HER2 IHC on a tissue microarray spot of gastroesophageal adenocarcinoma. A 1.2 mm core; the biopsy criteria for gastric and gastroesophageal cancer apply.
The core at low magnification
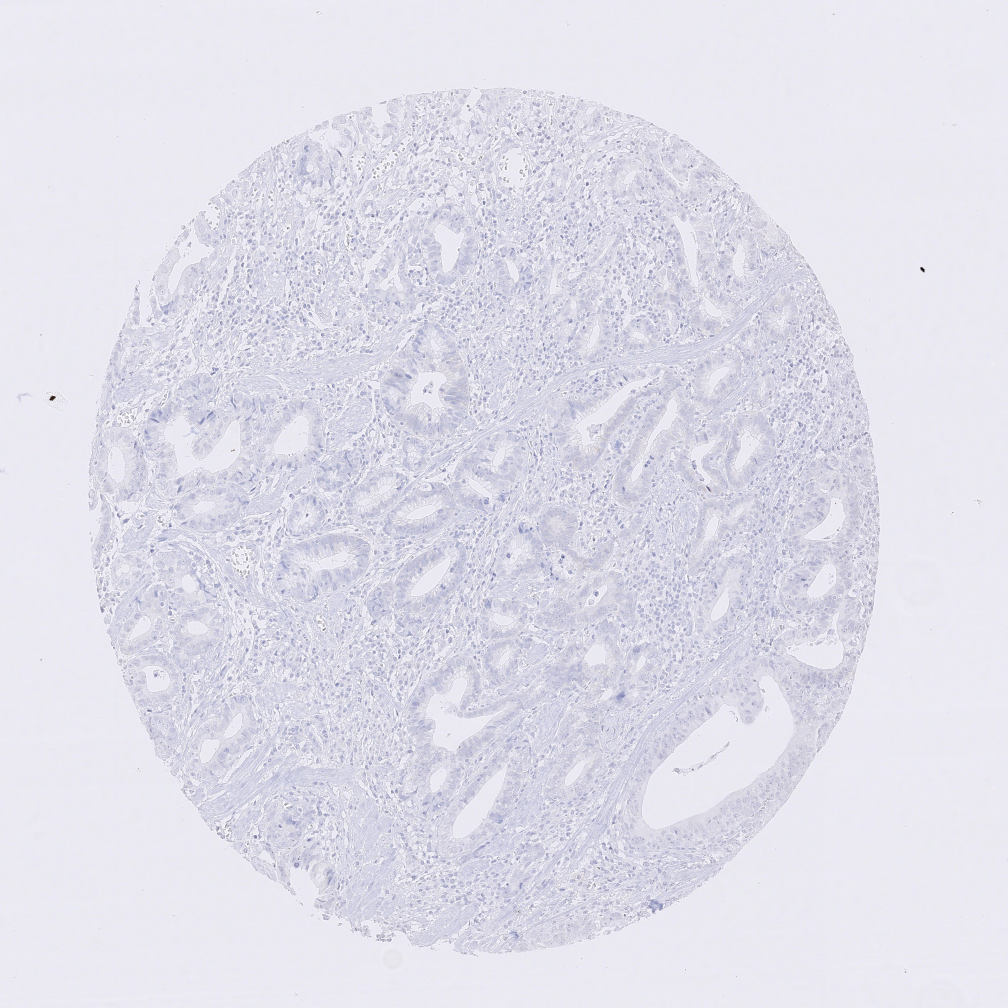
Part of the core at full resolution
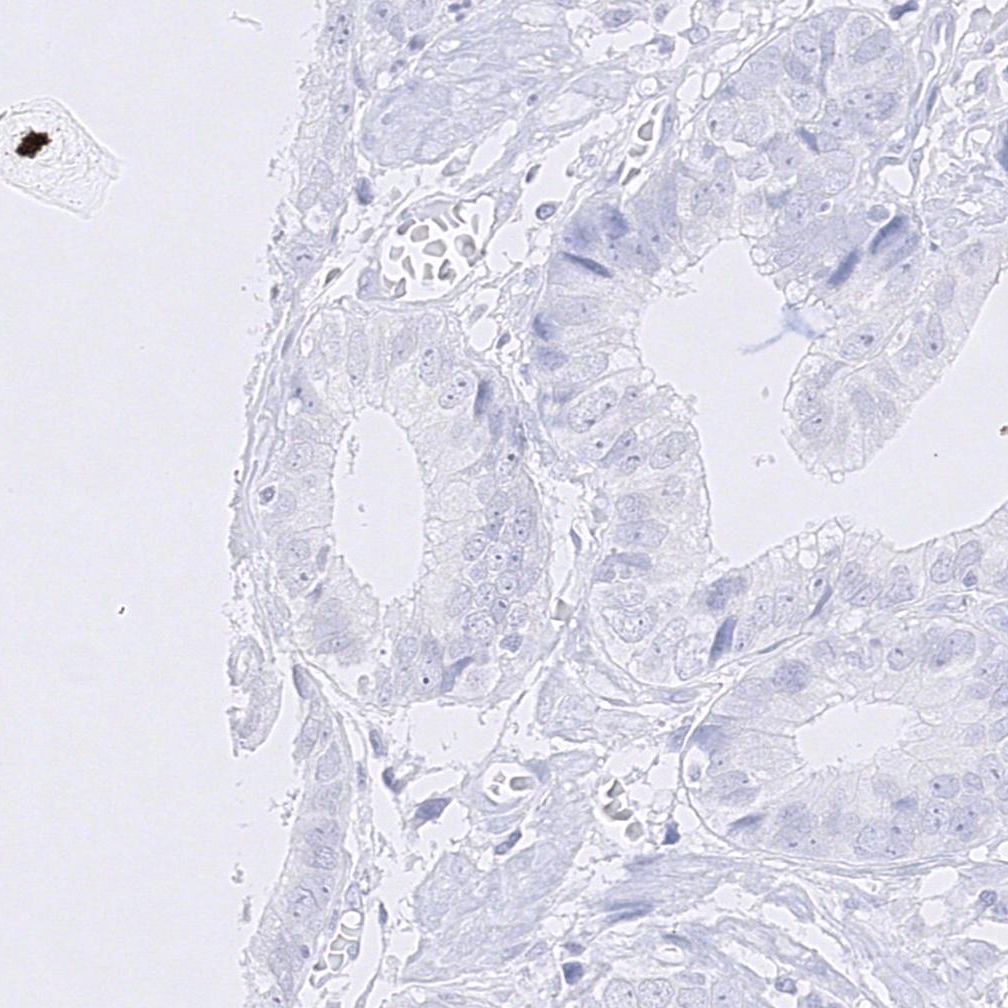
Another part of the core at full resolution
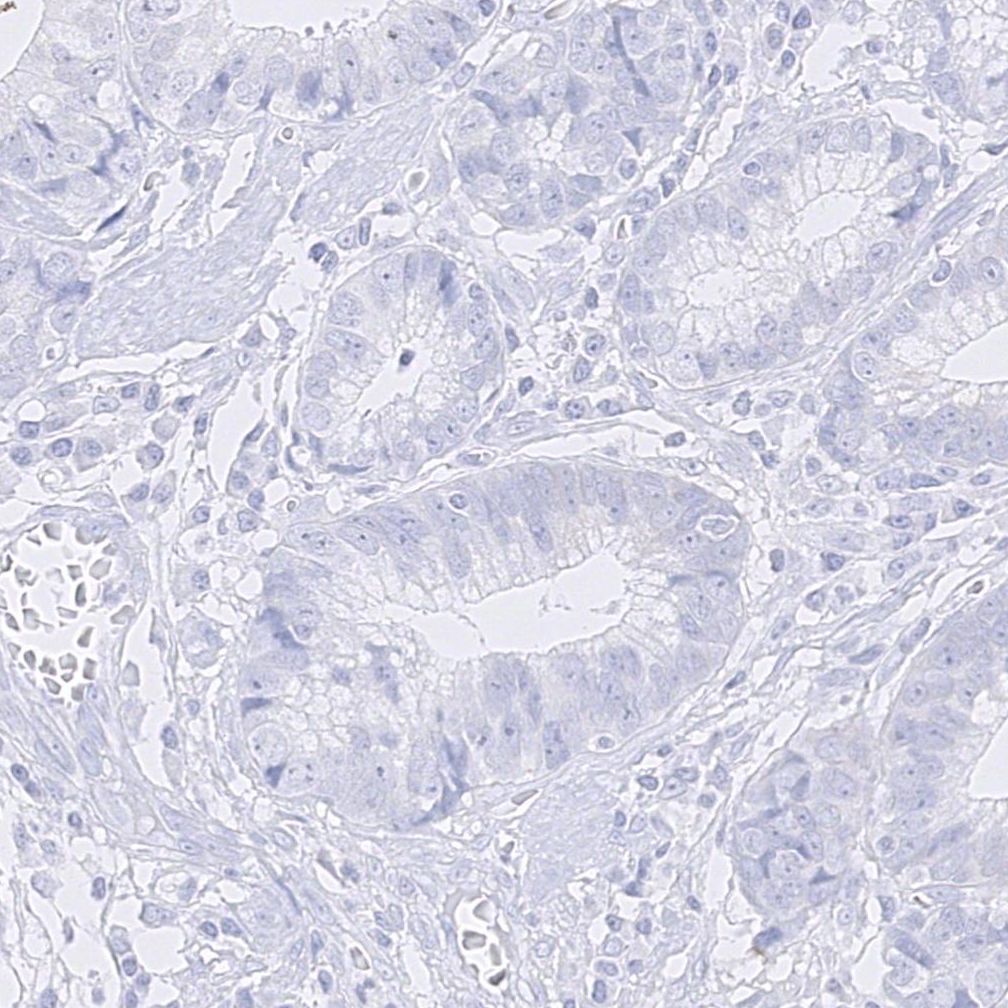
HER2 score: 0
Interpretation: negative